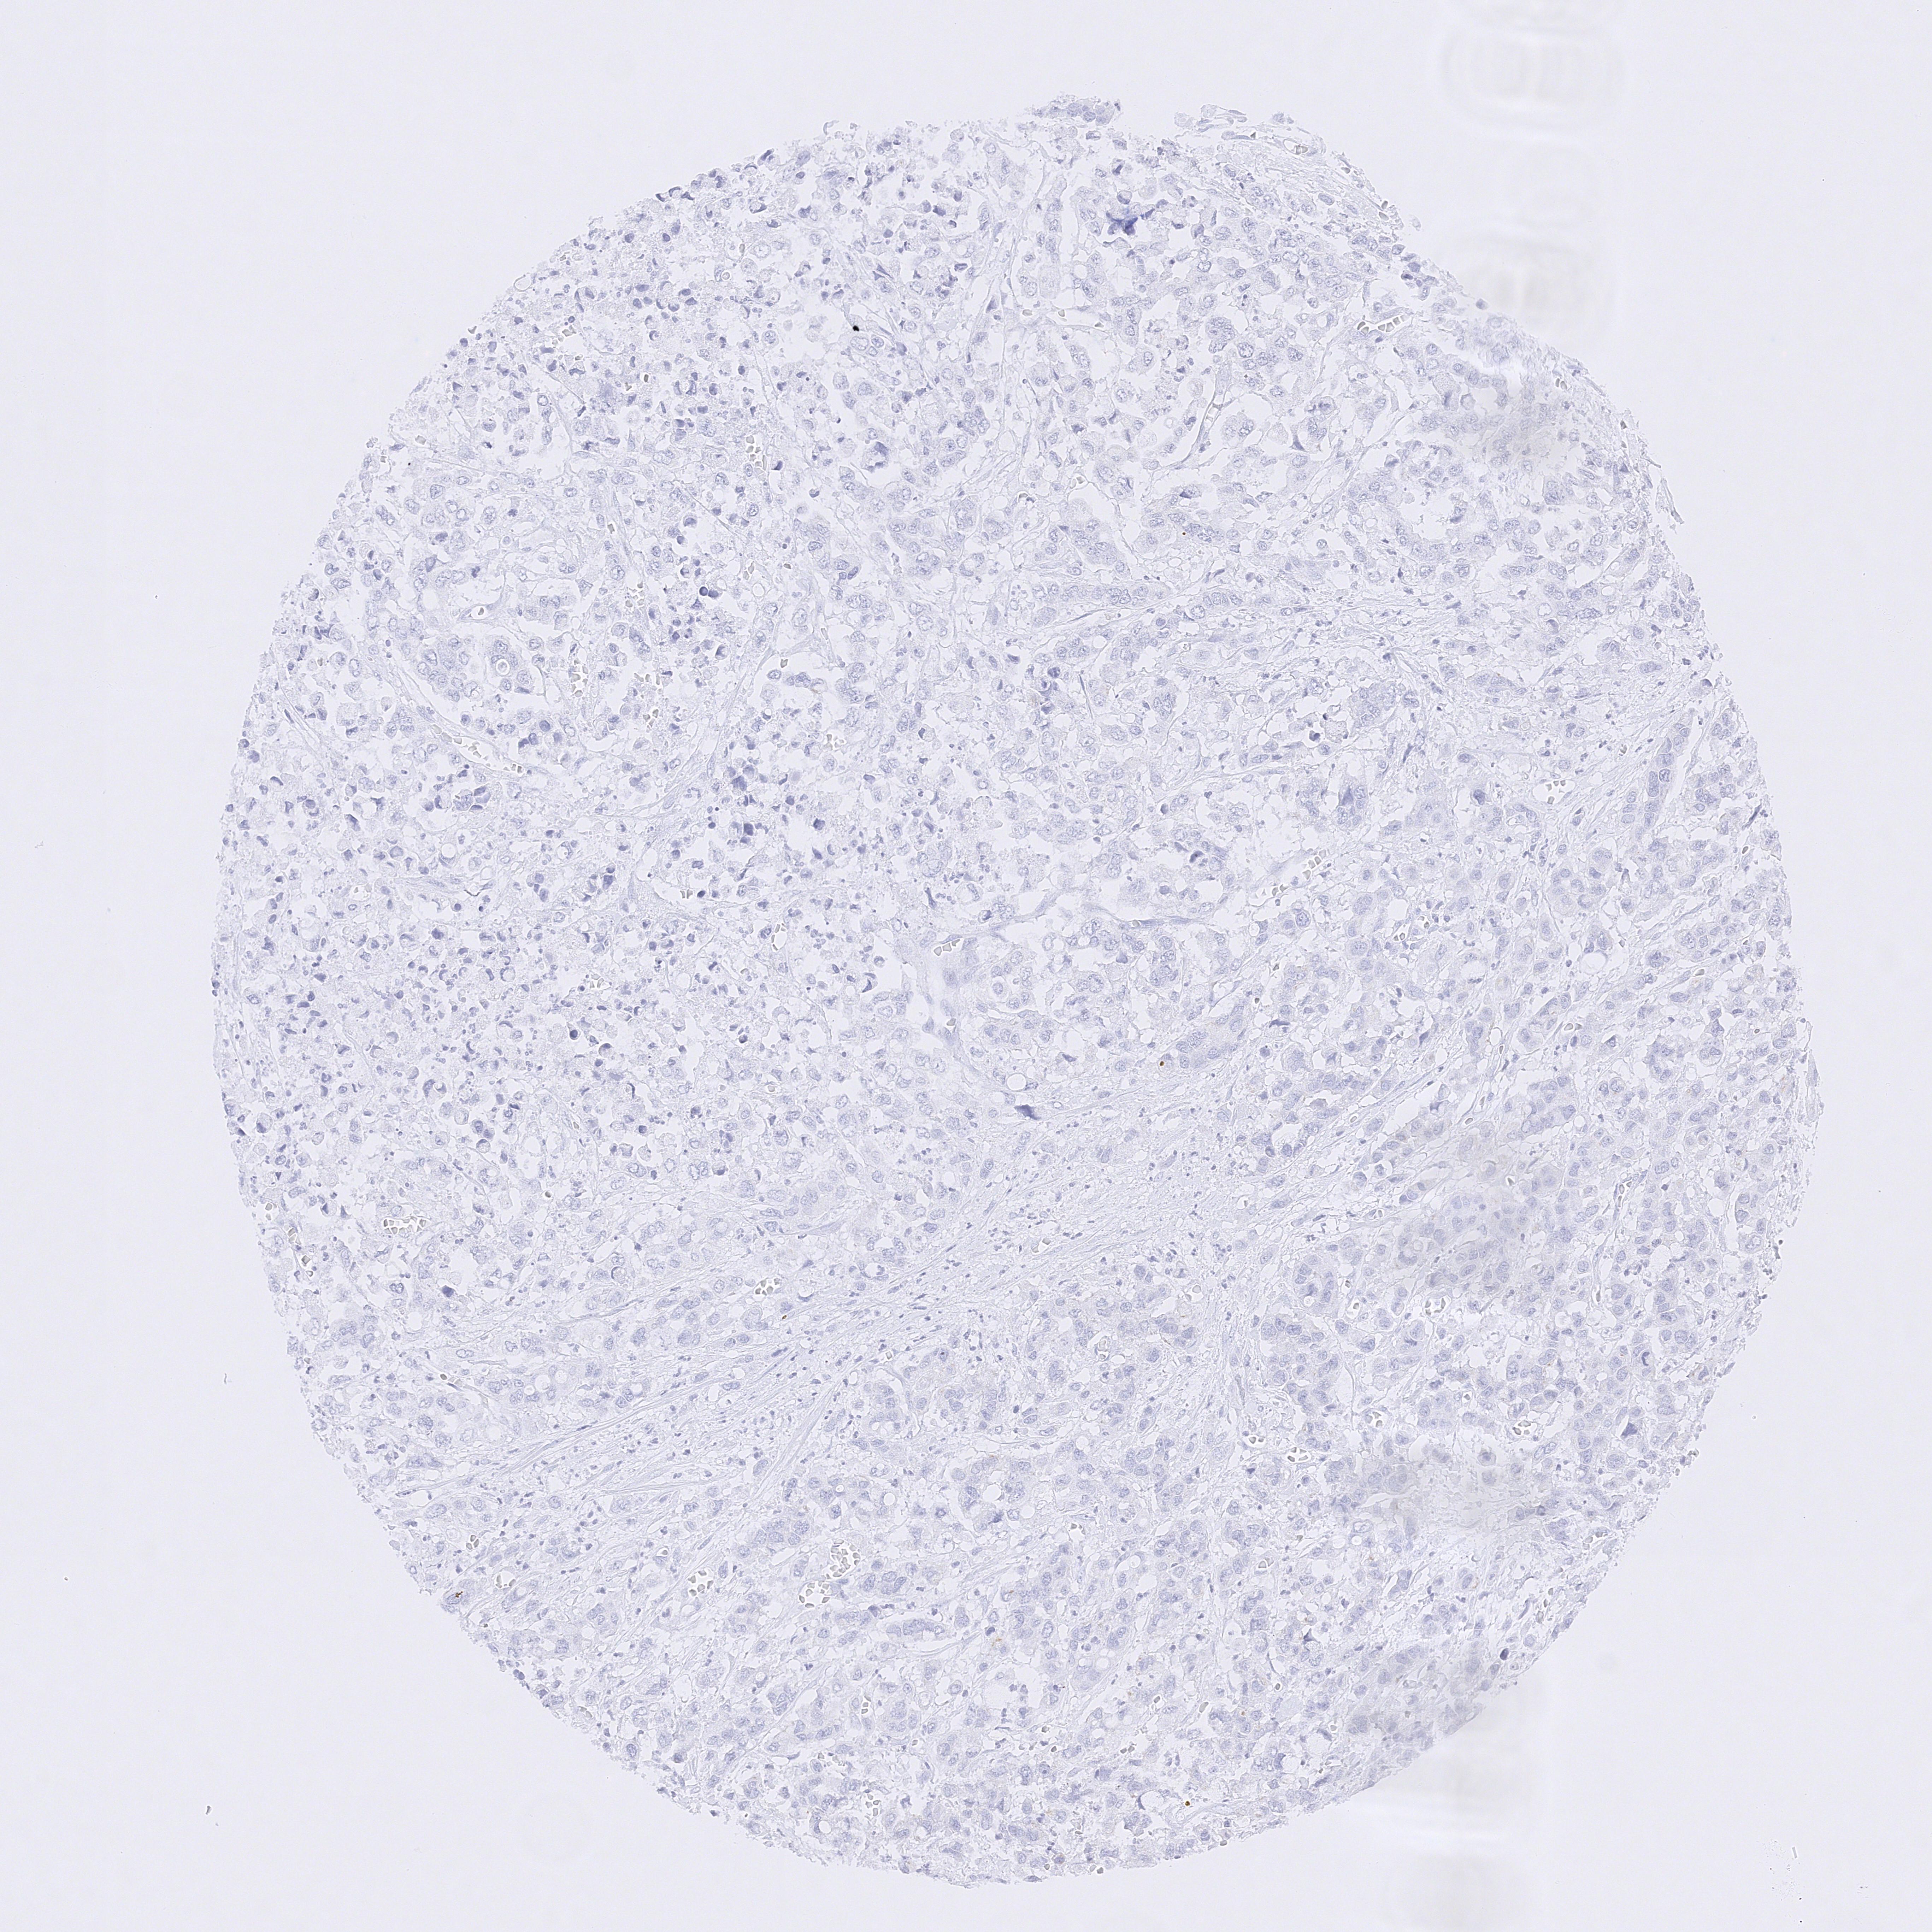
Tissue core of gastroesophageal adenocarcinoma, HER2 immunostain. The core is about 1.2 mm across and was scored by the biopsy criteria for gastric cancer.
HER2 IHC score 0, negative.